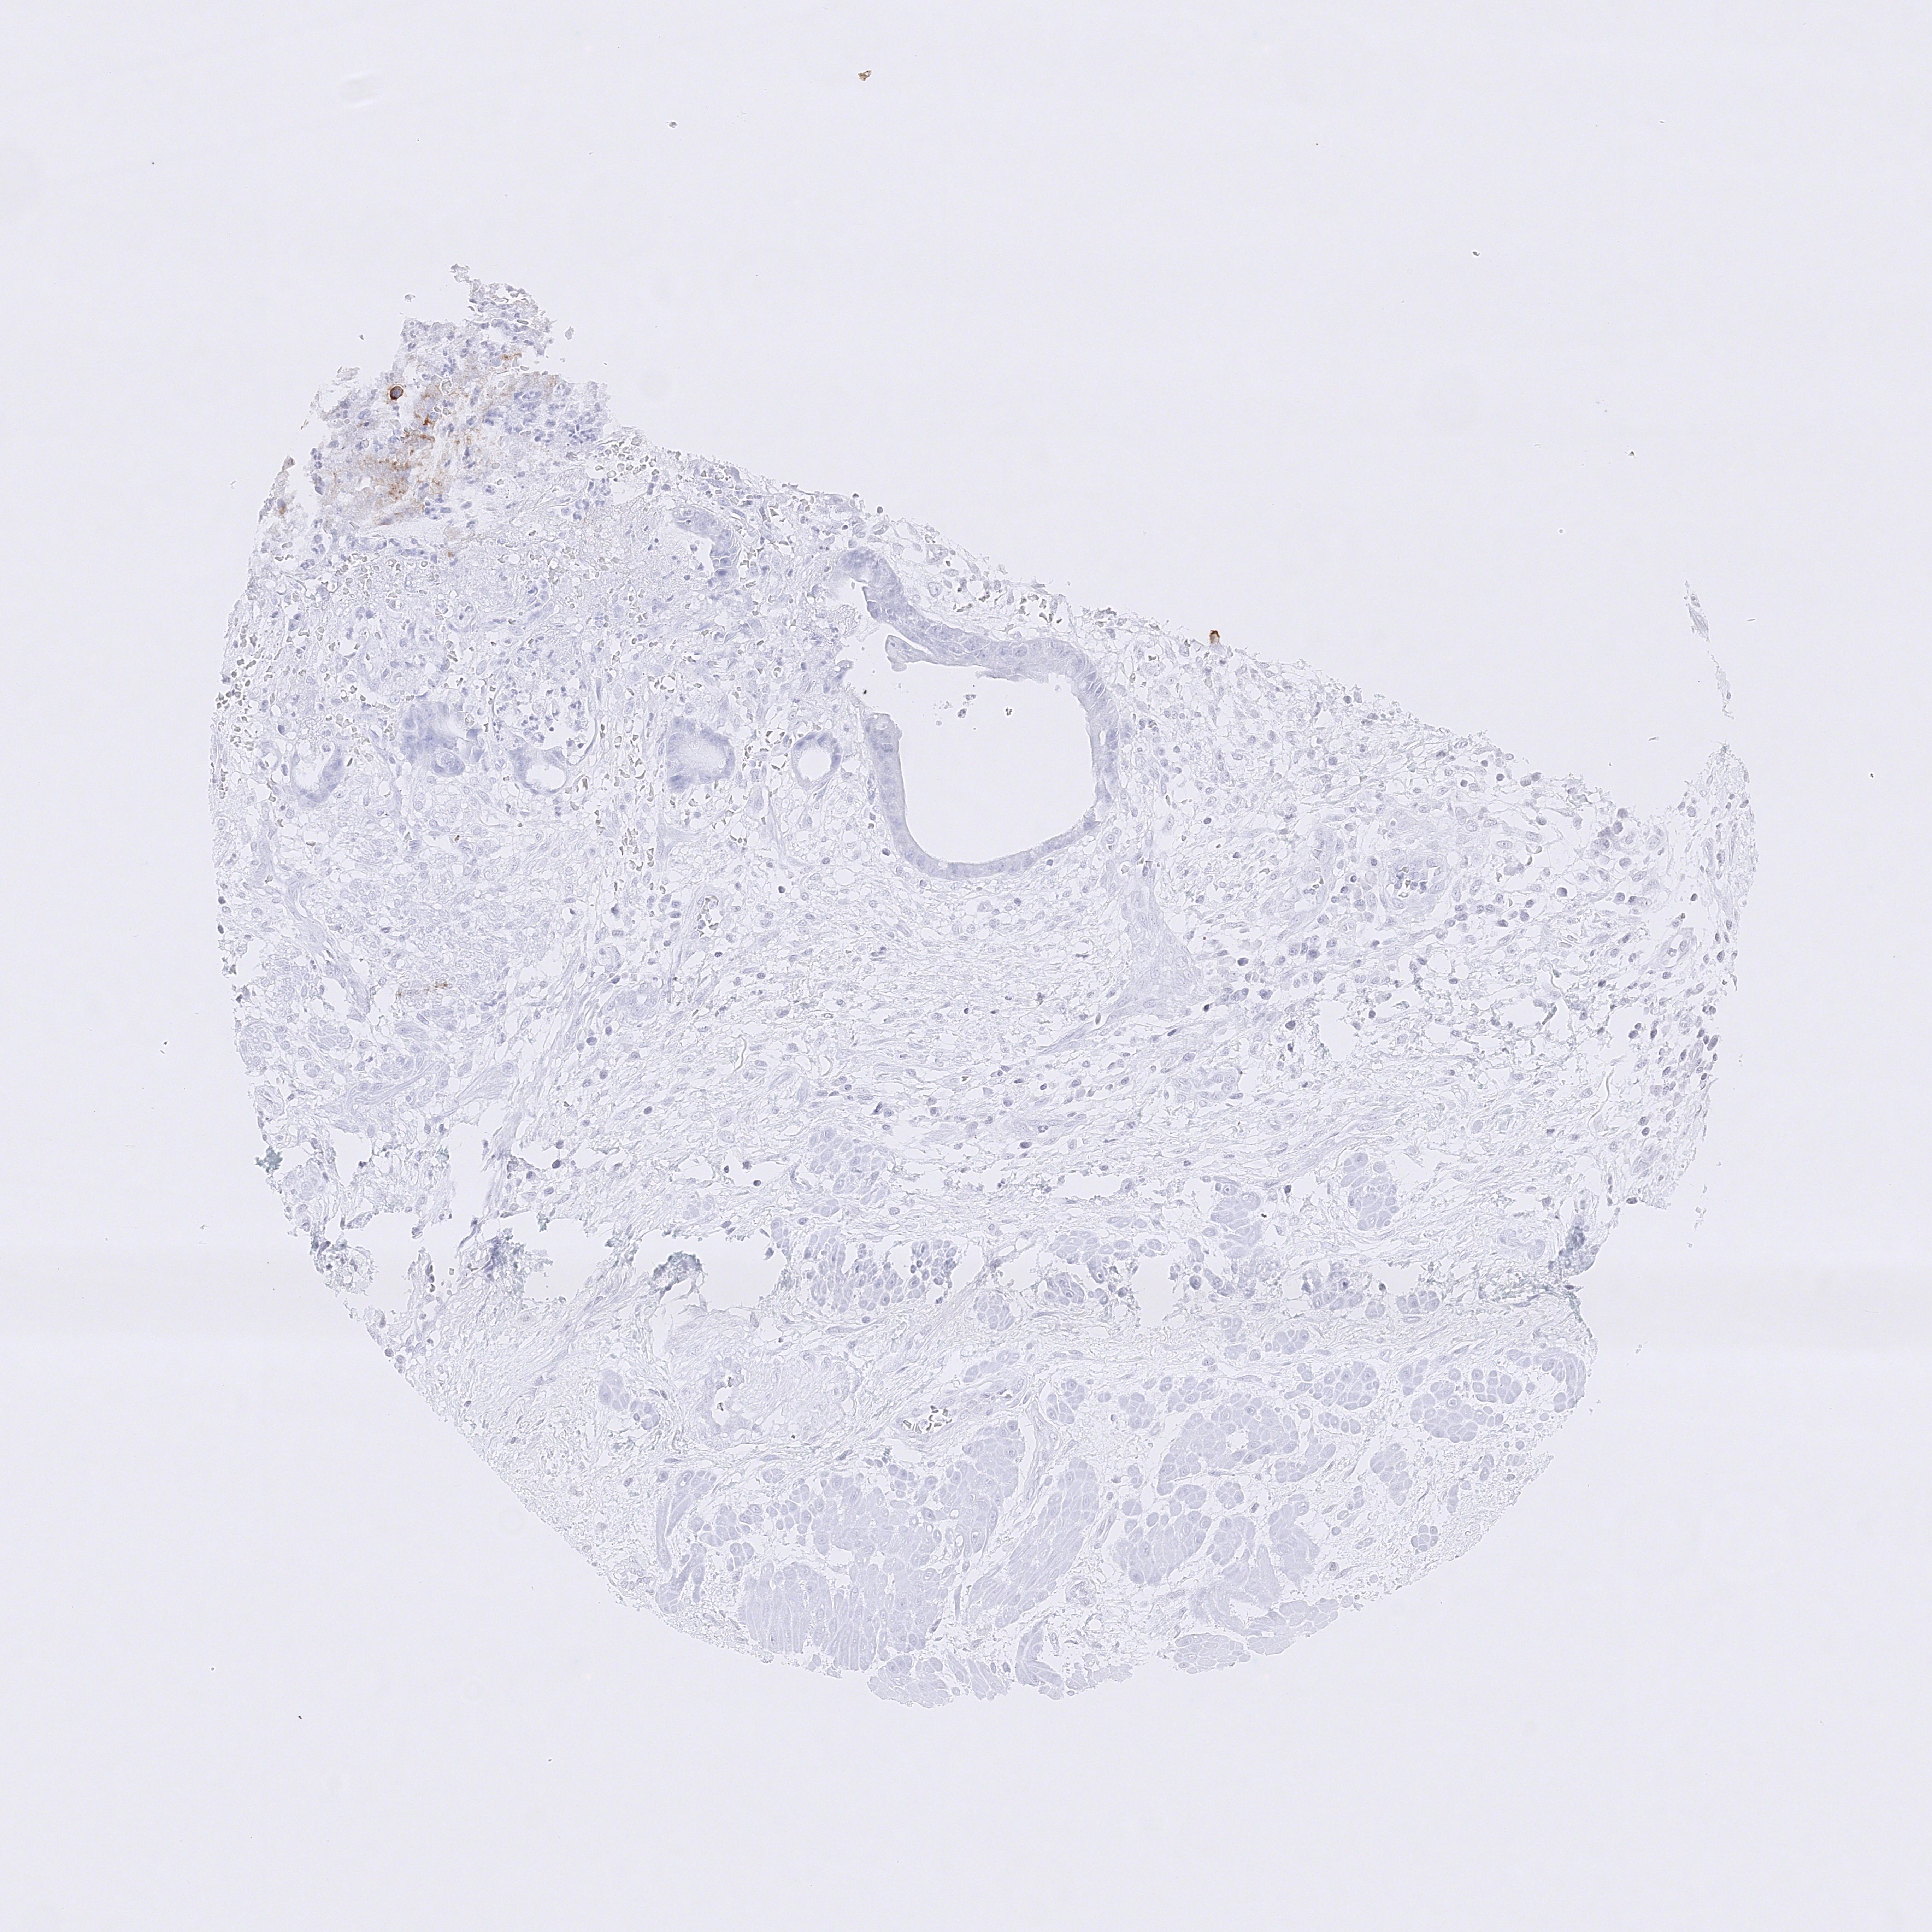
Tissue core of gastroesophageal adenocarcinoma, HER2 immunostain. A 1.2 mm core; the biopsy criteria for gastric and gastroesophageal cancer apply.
HER2 IHC score: 0, negative. This score means no membrane staining, or staining in fewer than 5 tumor cells.